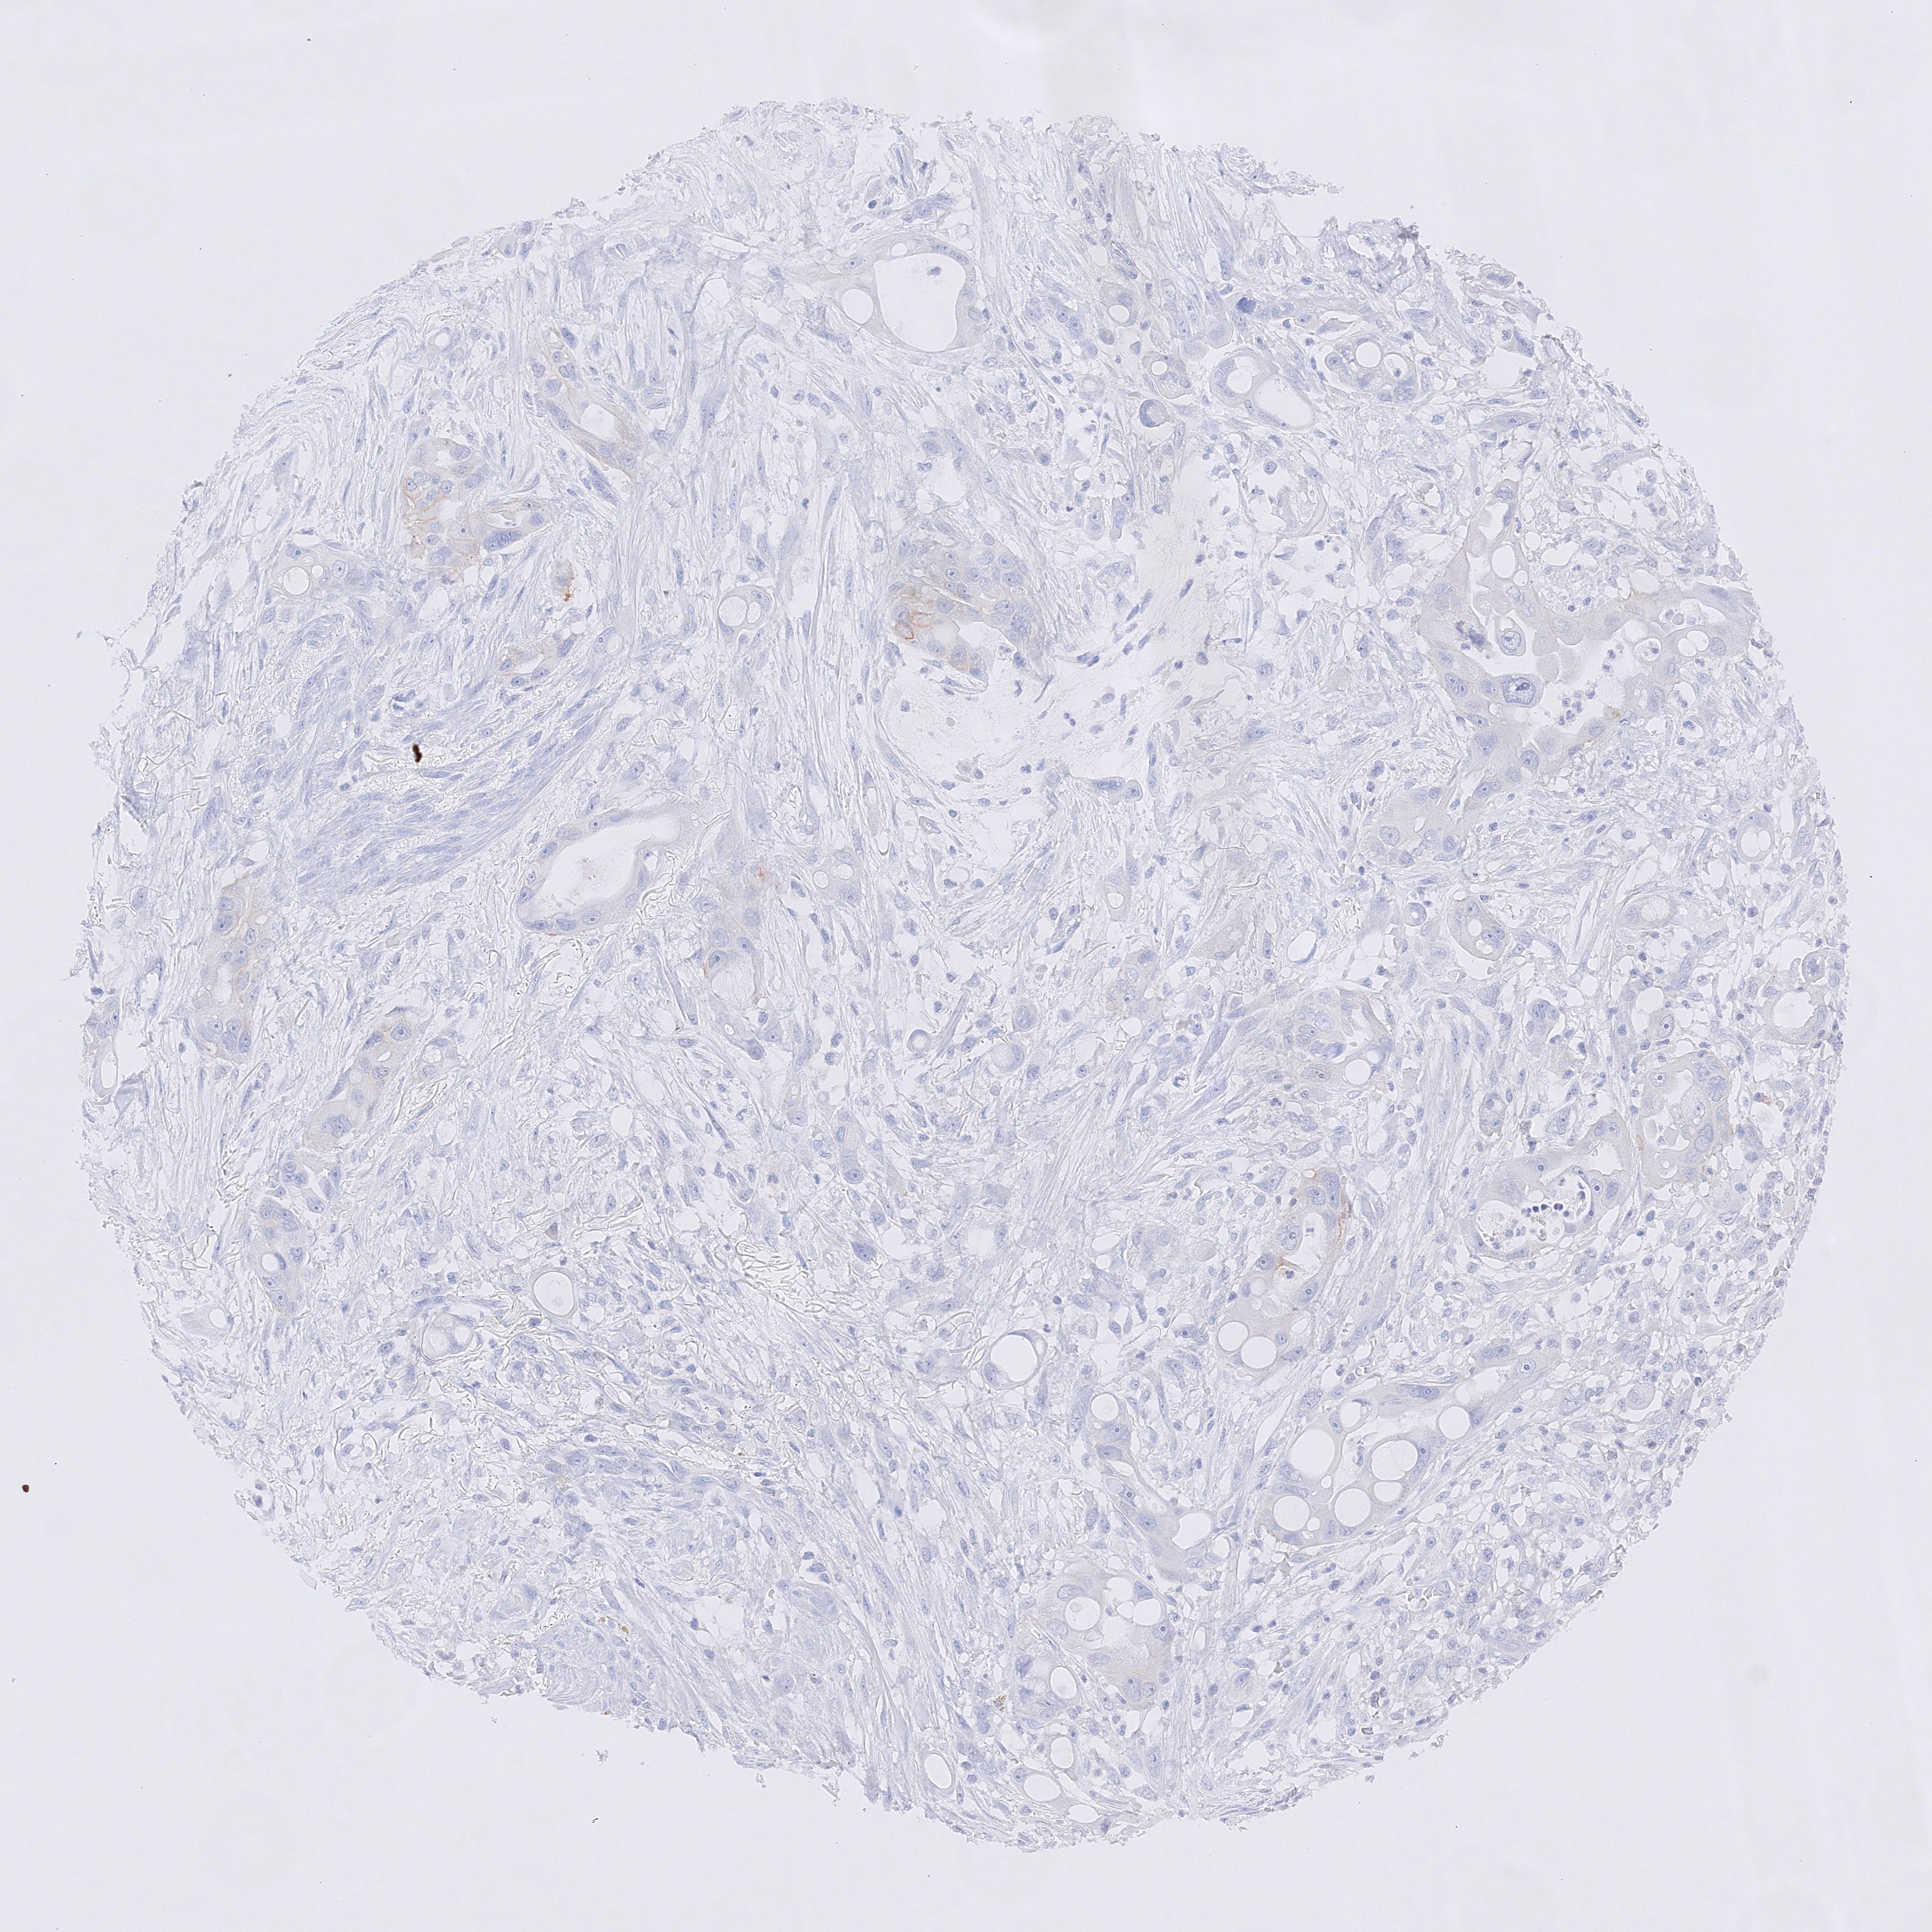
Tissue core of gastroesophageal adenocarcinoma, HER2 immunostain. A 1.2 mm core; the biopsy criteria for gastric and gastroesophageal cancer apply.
HER2 status: negative